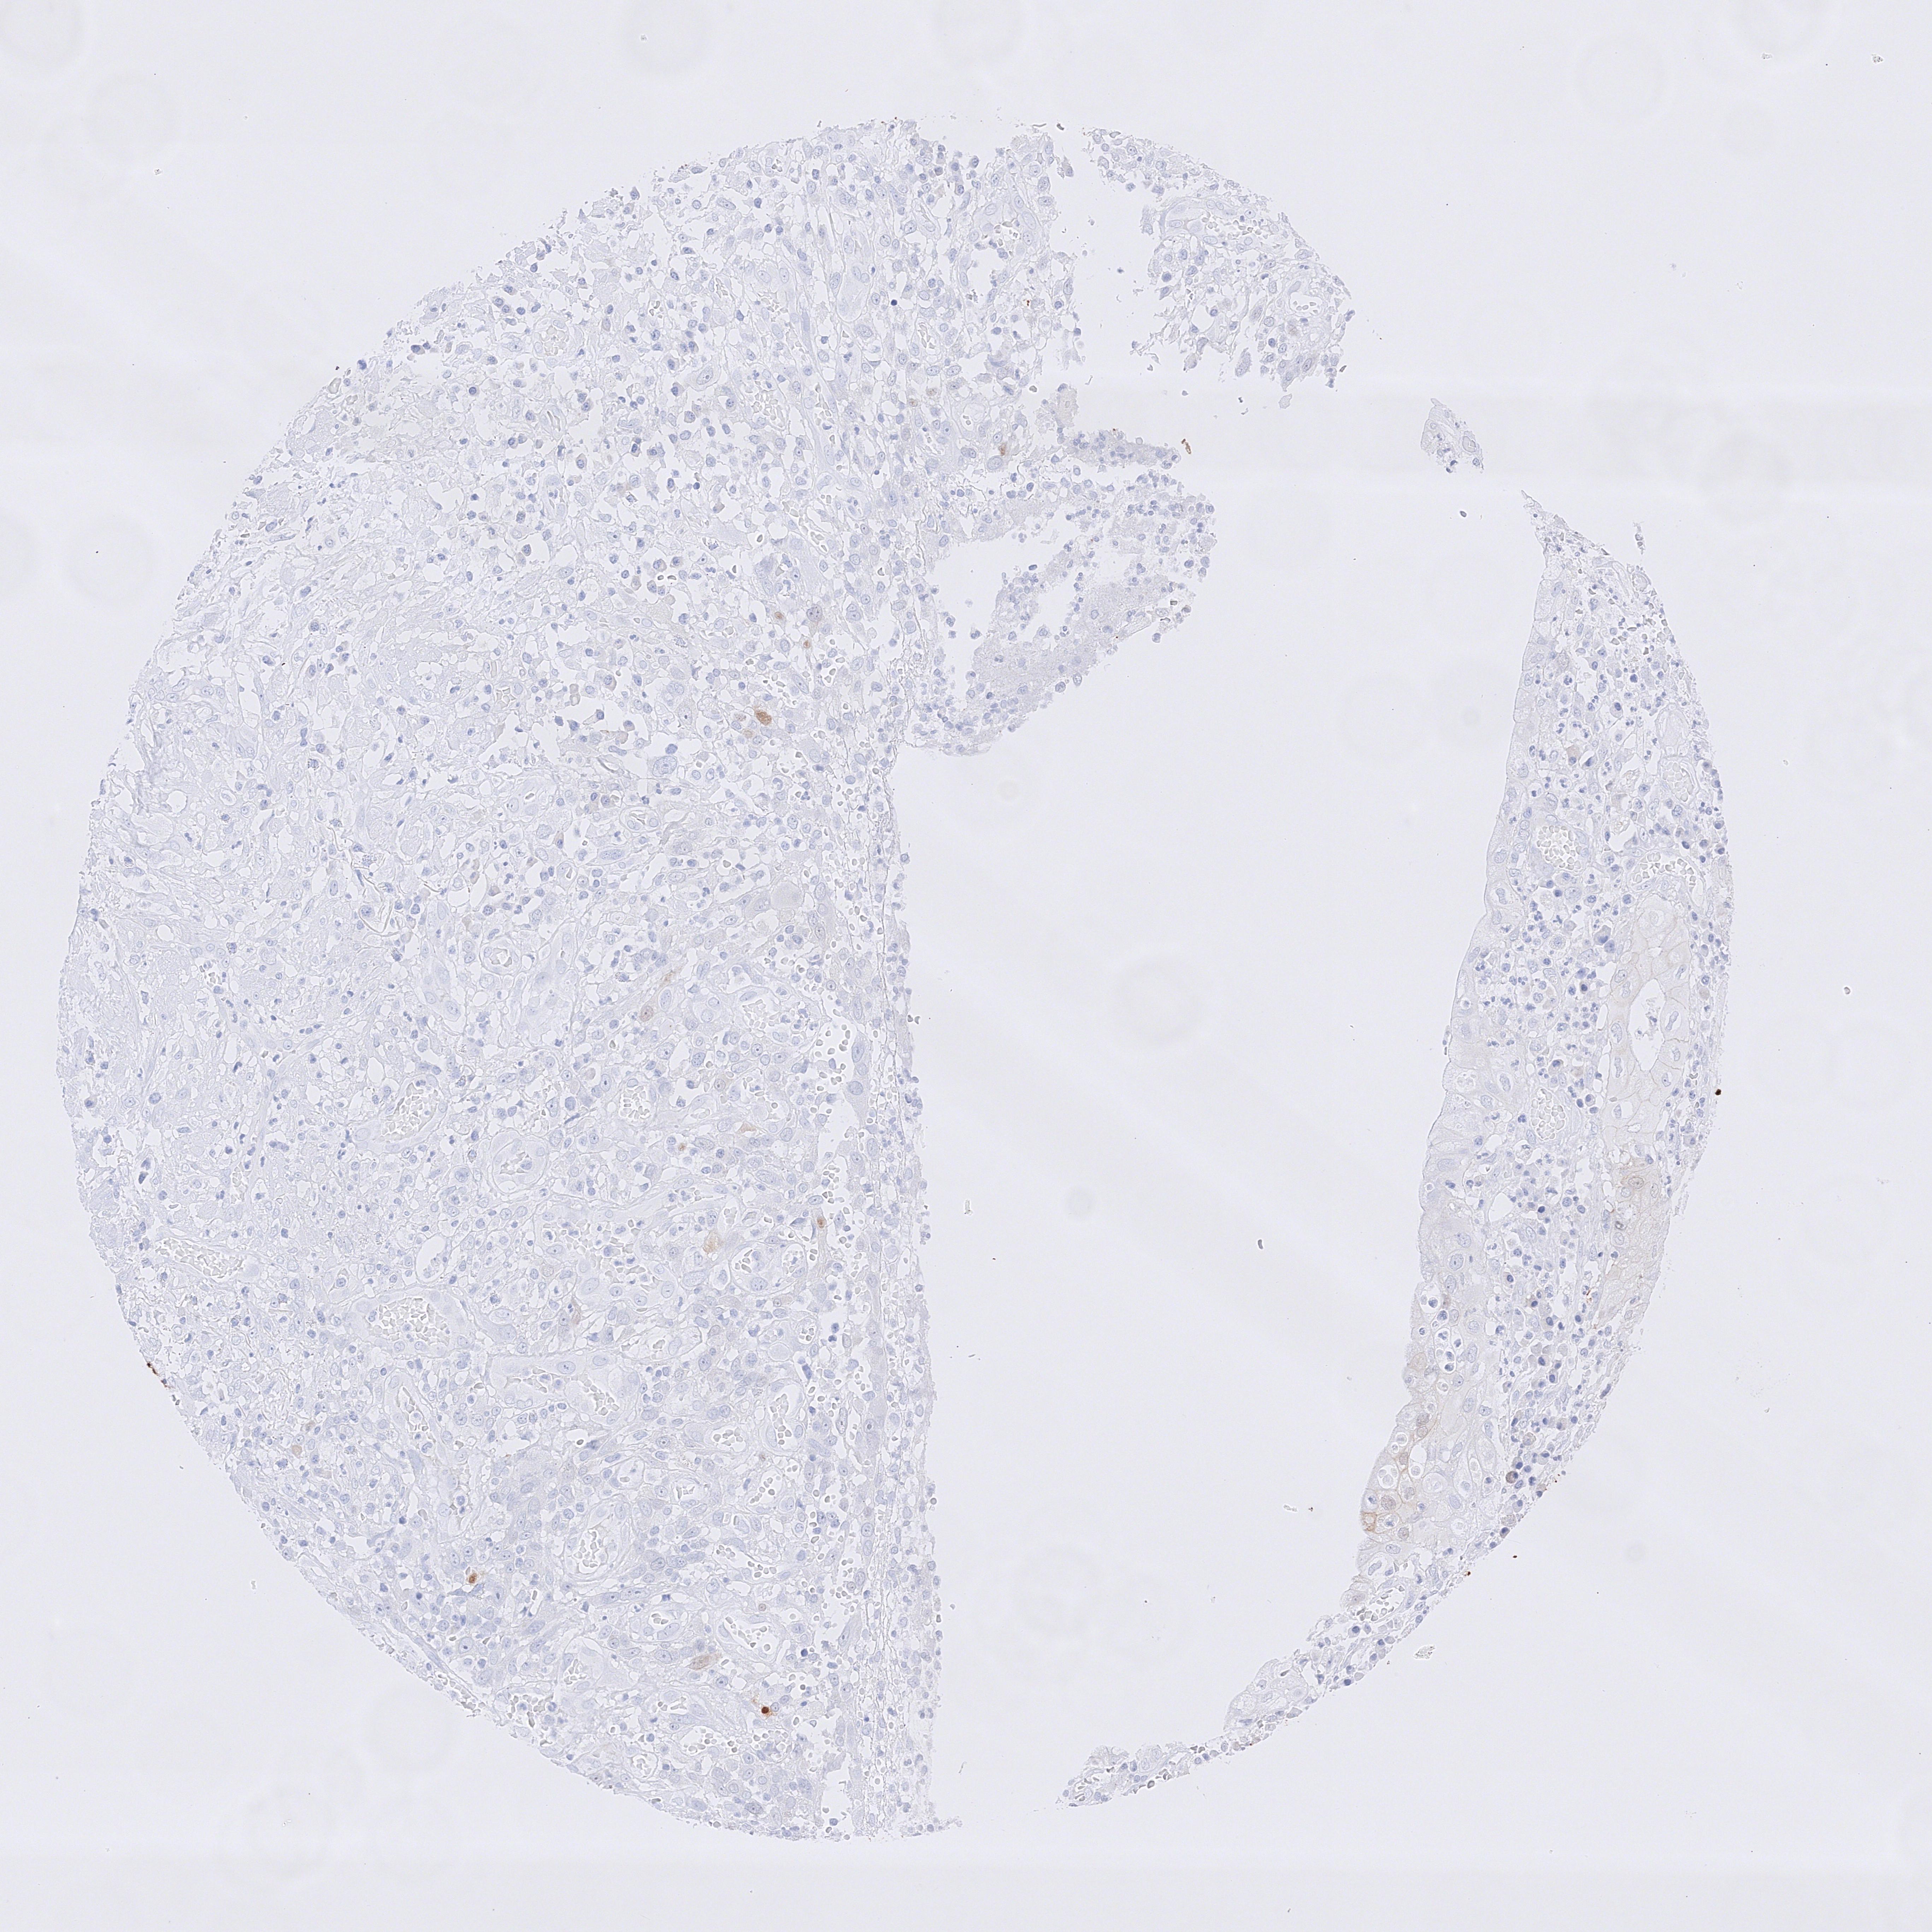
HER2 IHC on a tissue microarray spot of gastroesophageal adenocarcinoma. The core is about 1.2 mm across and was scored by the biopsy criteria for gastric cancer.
HER2 status: negative